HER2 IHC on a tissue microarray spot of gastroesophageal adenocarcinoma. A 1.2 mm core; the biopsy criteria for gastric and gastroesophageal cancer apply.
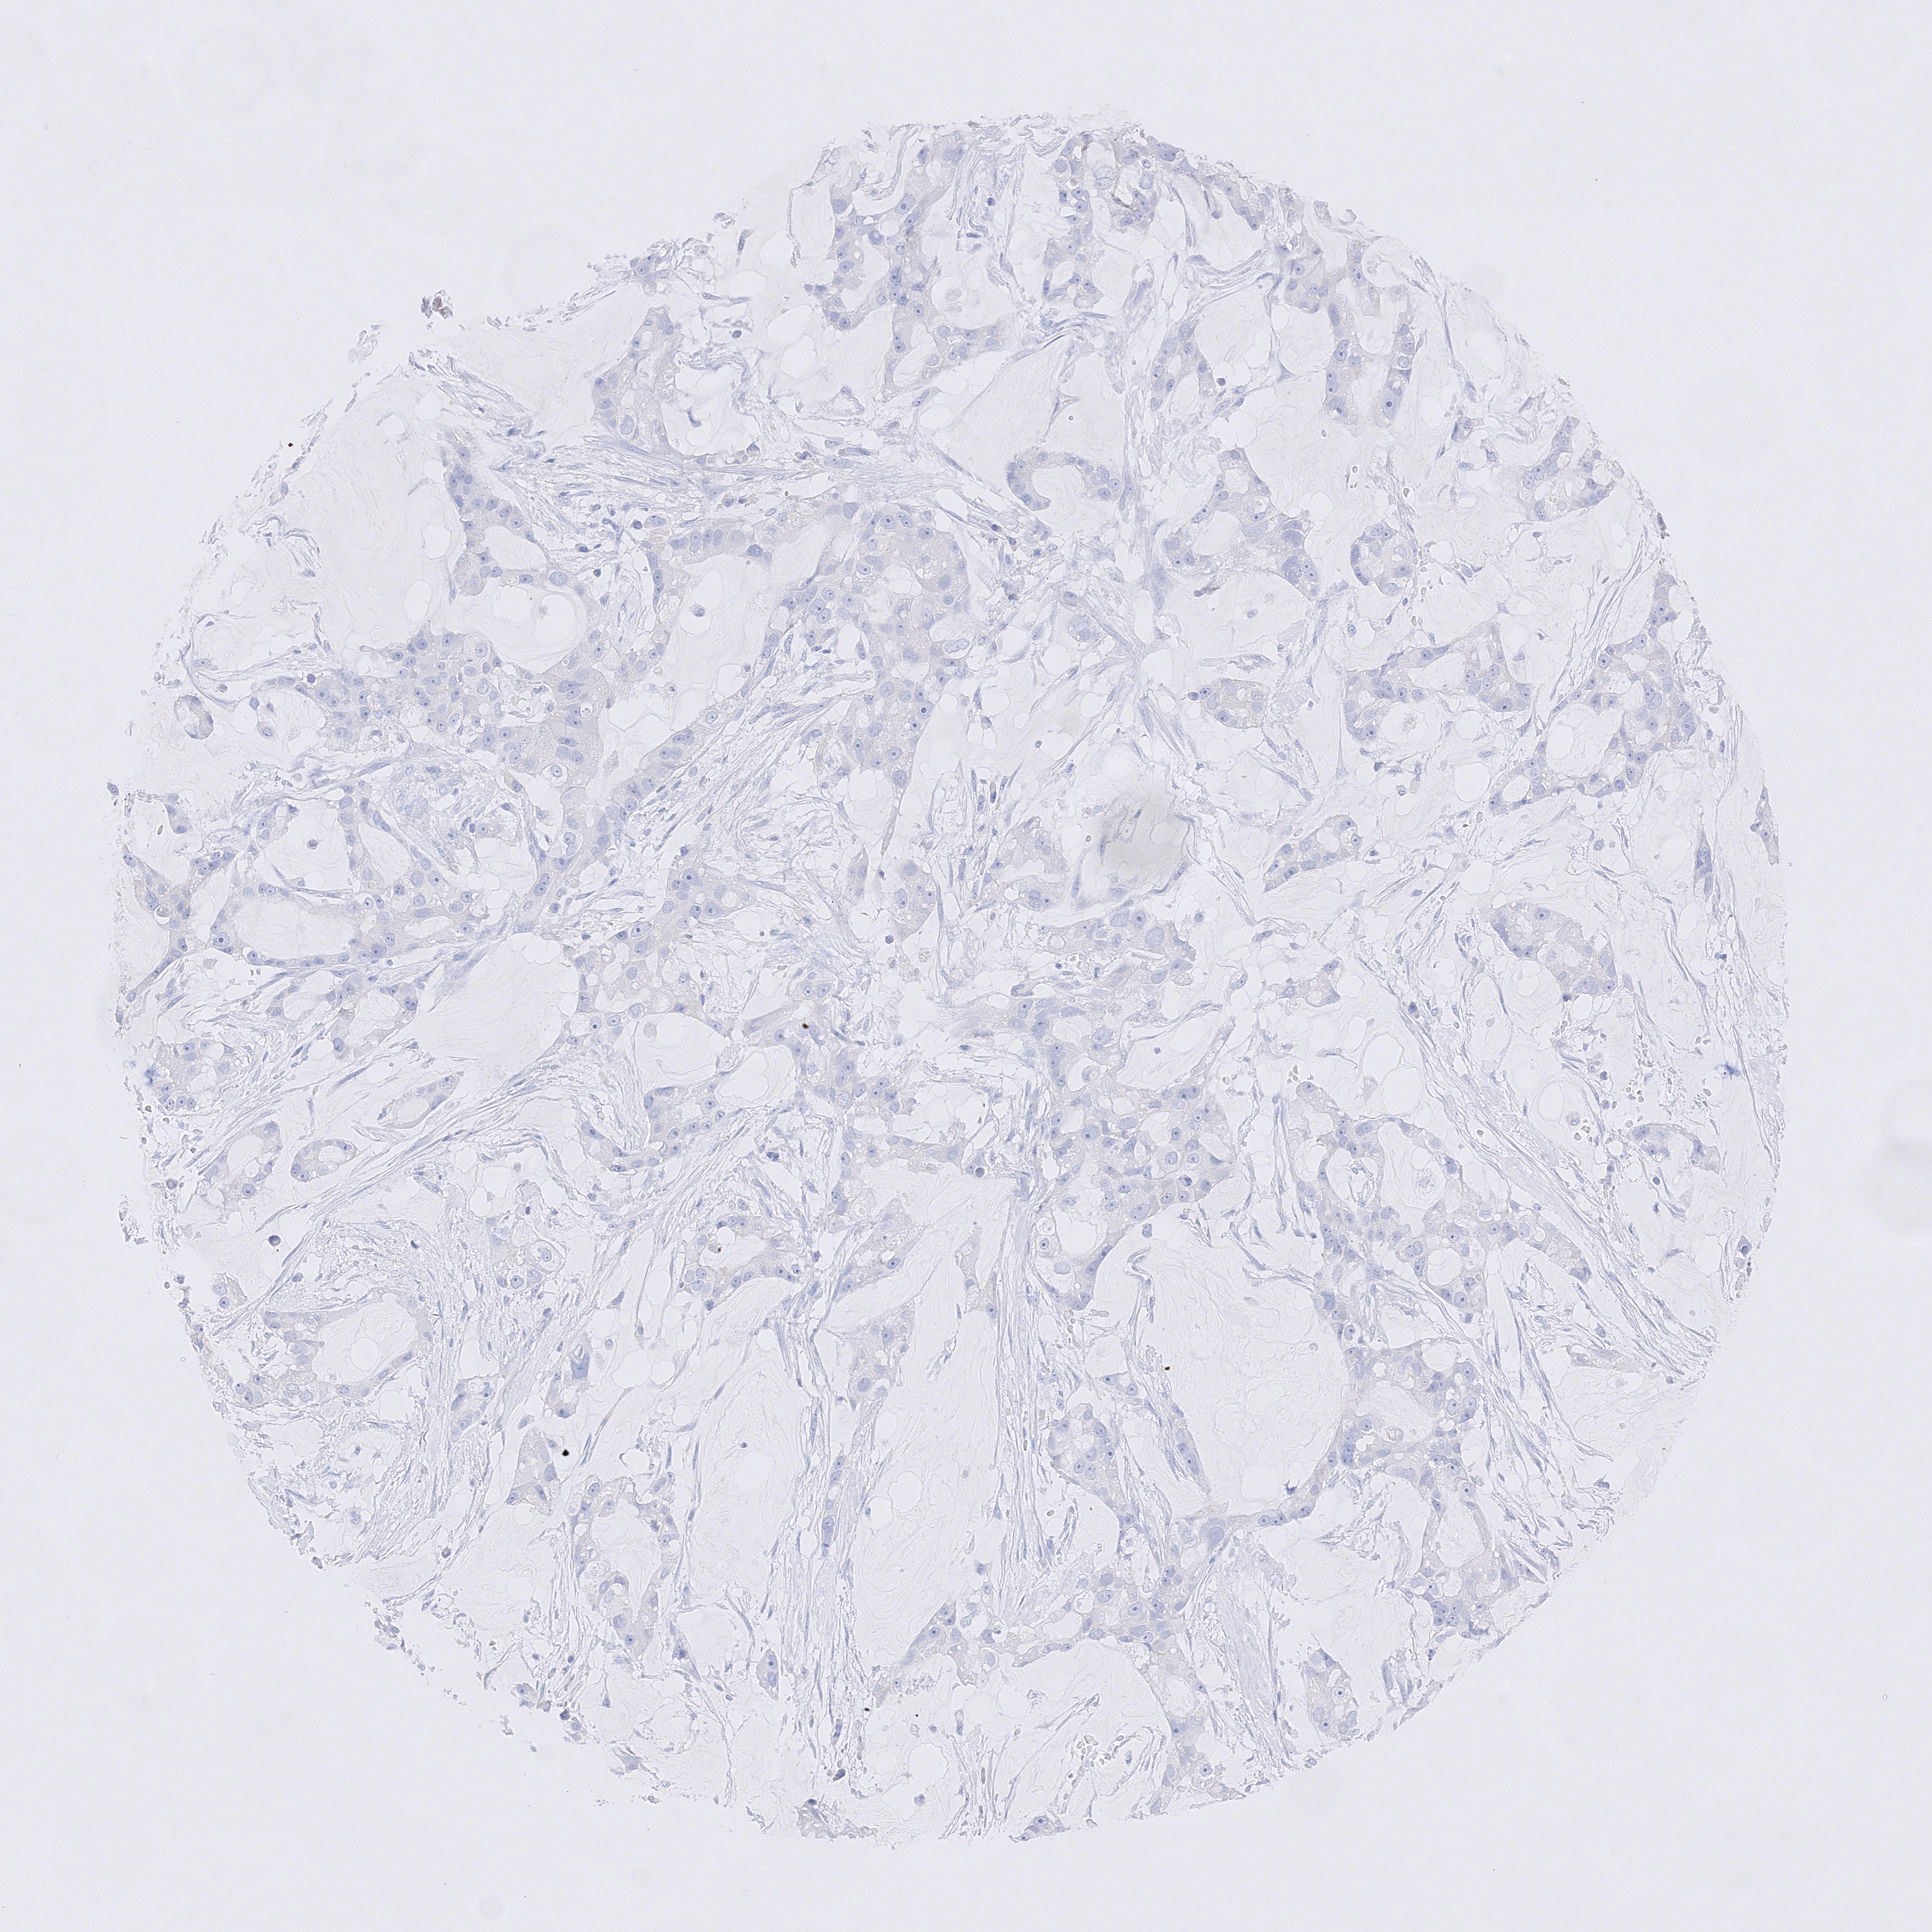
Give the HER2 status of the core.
The core is HER2-negative.